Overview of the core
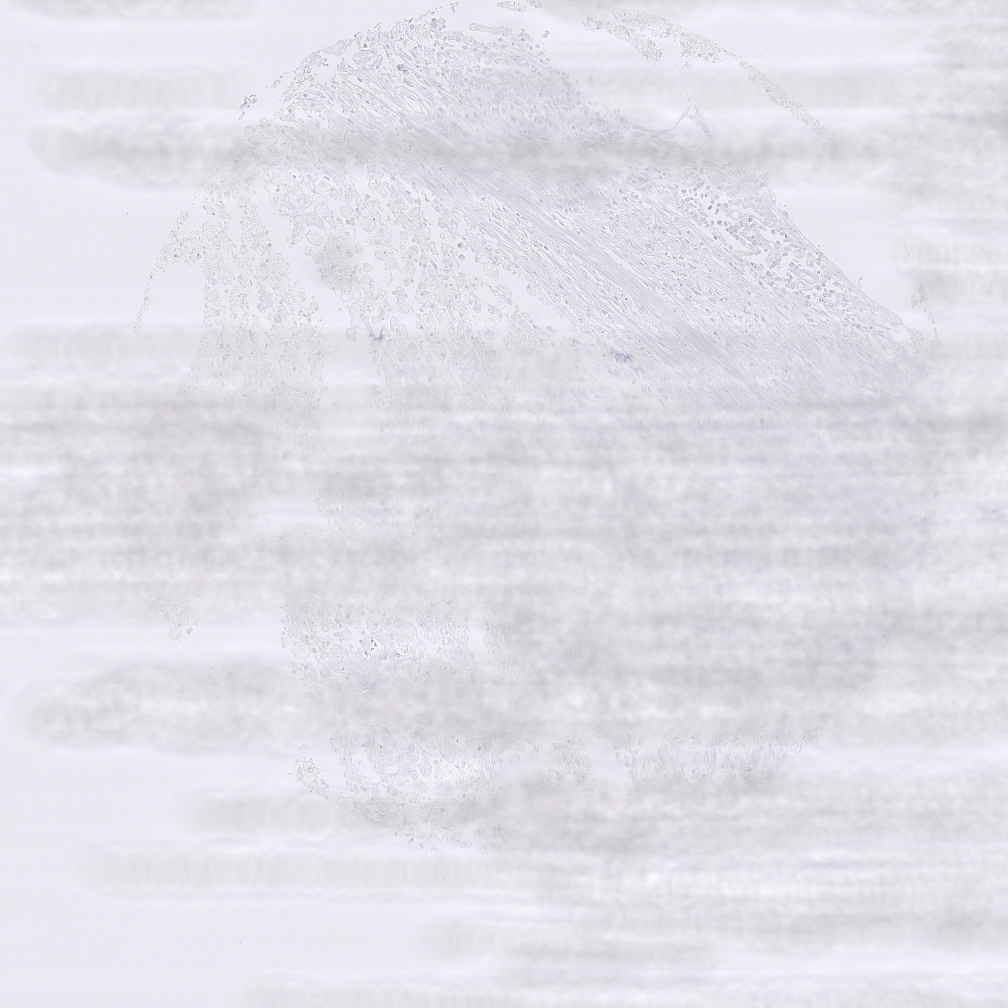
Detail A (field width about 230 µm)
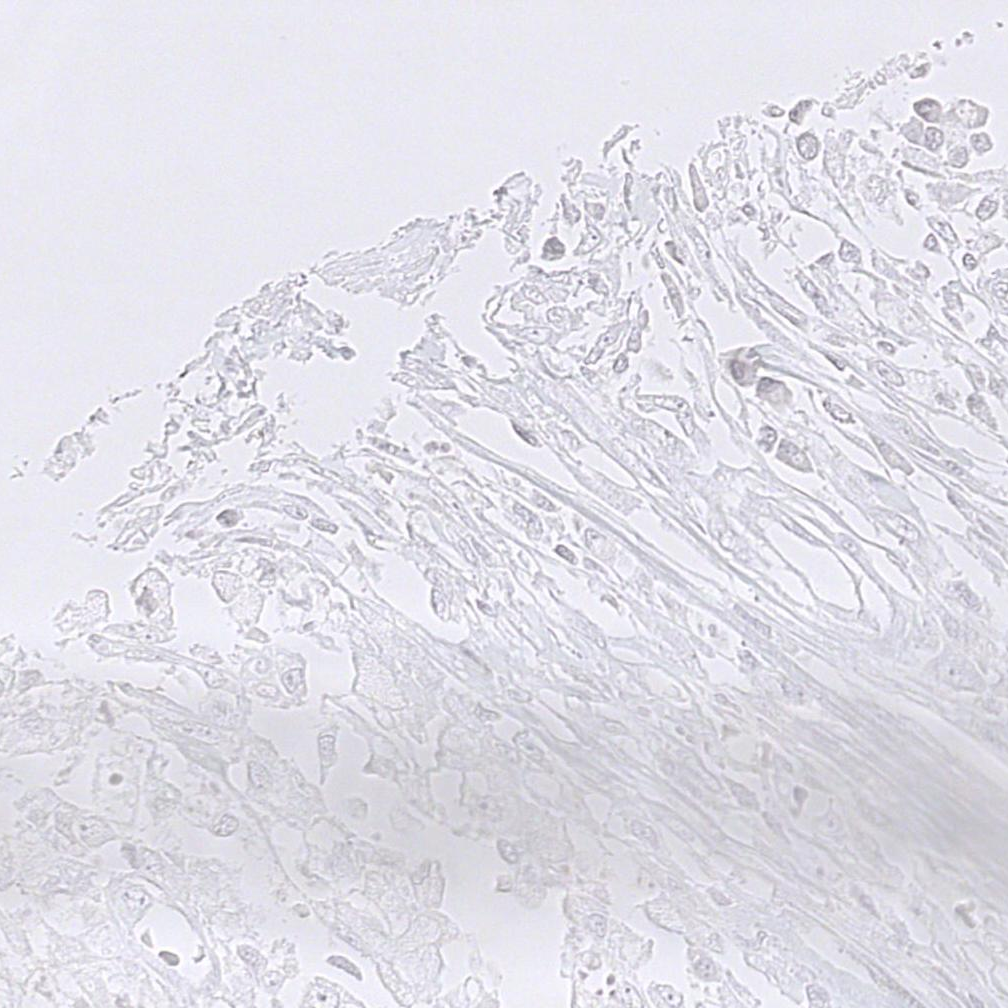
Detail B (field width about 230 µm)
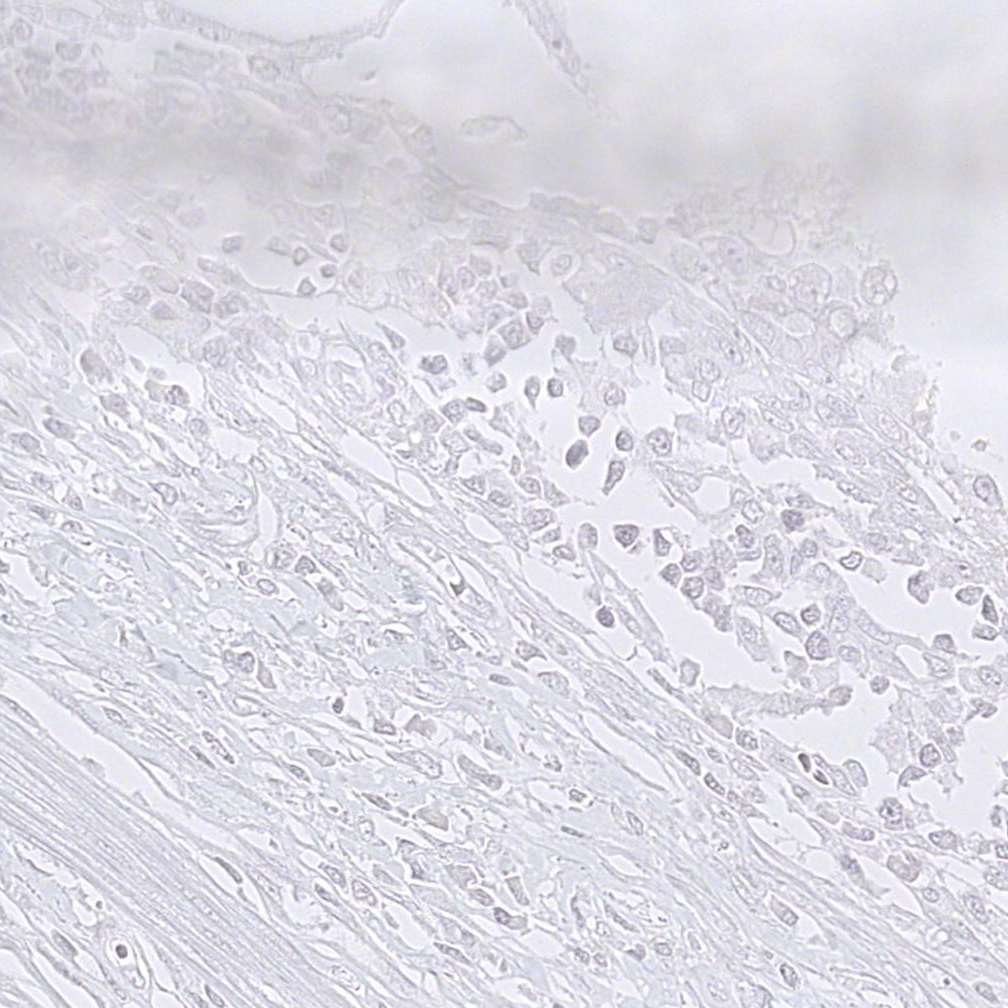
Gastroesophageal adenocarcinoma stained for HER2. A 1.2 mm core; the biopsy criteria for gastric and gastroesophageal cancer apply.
IHC score 0, defined as no group of 5 or more tumor cells with membrane staining. The result is negative.